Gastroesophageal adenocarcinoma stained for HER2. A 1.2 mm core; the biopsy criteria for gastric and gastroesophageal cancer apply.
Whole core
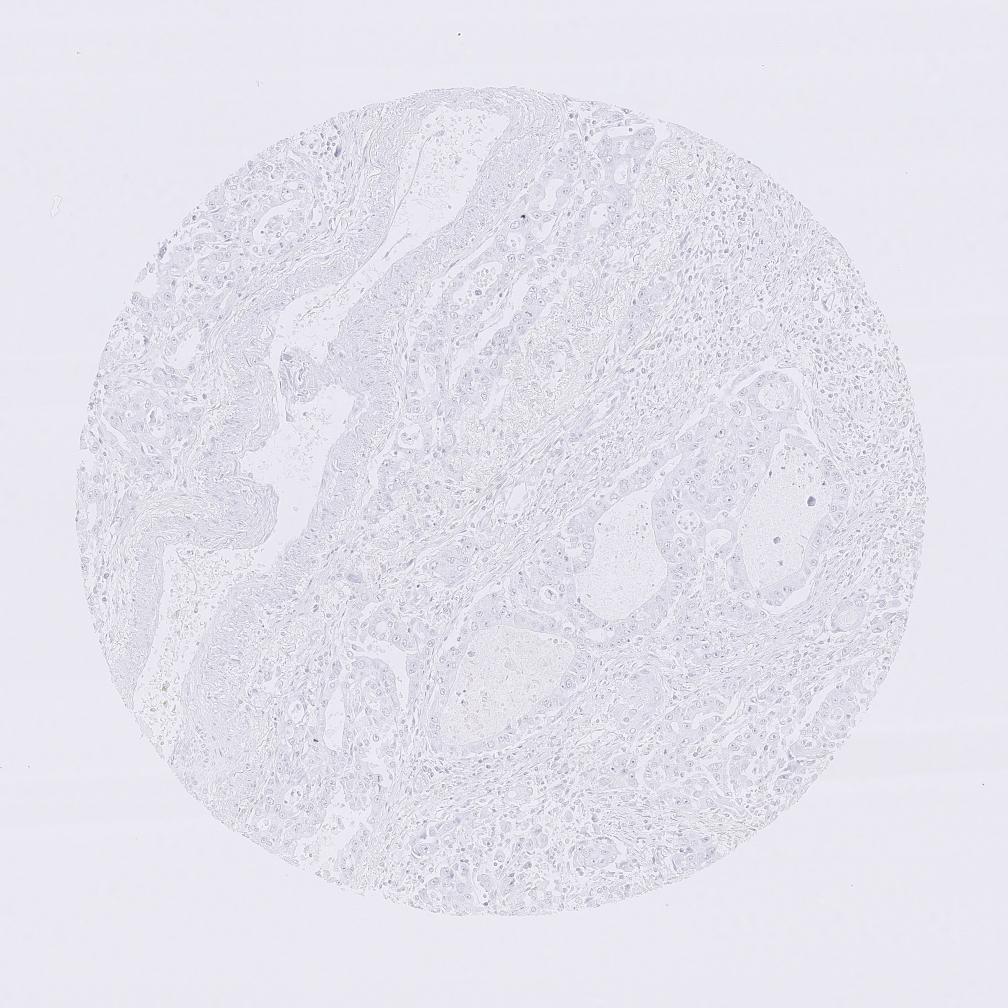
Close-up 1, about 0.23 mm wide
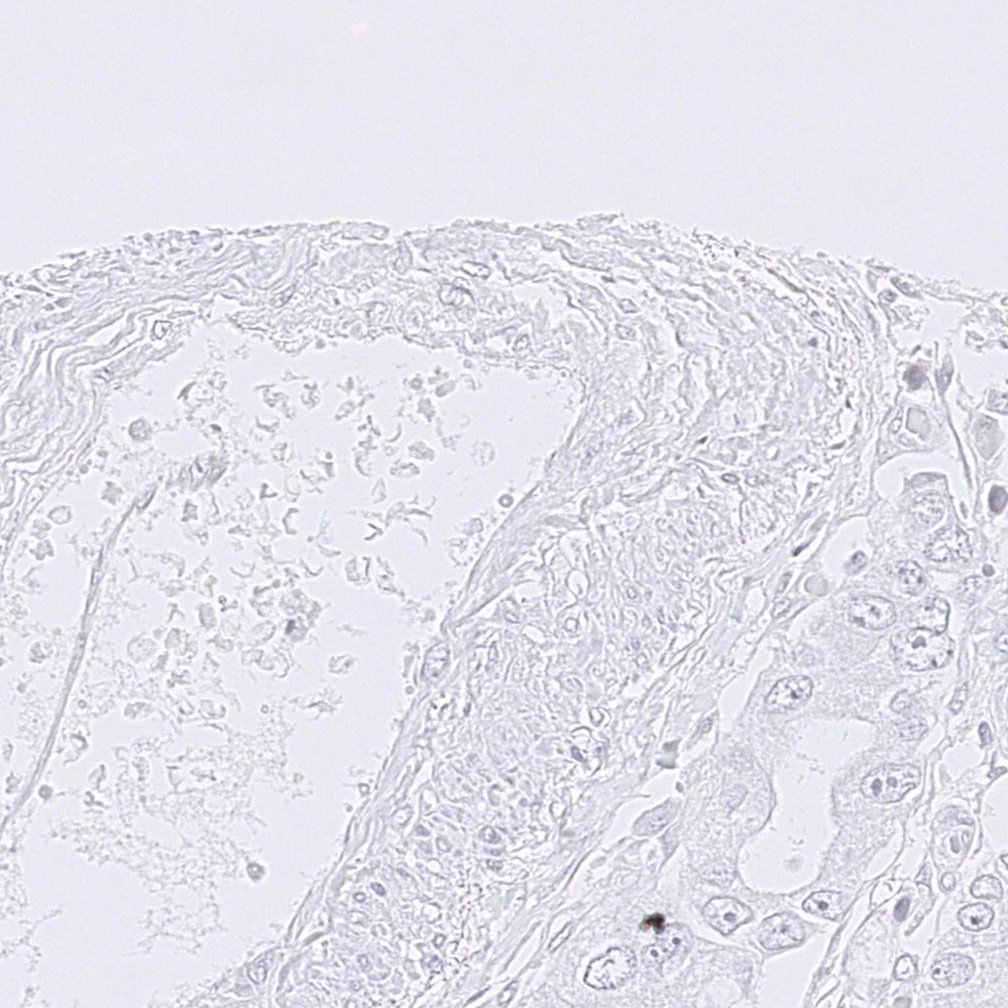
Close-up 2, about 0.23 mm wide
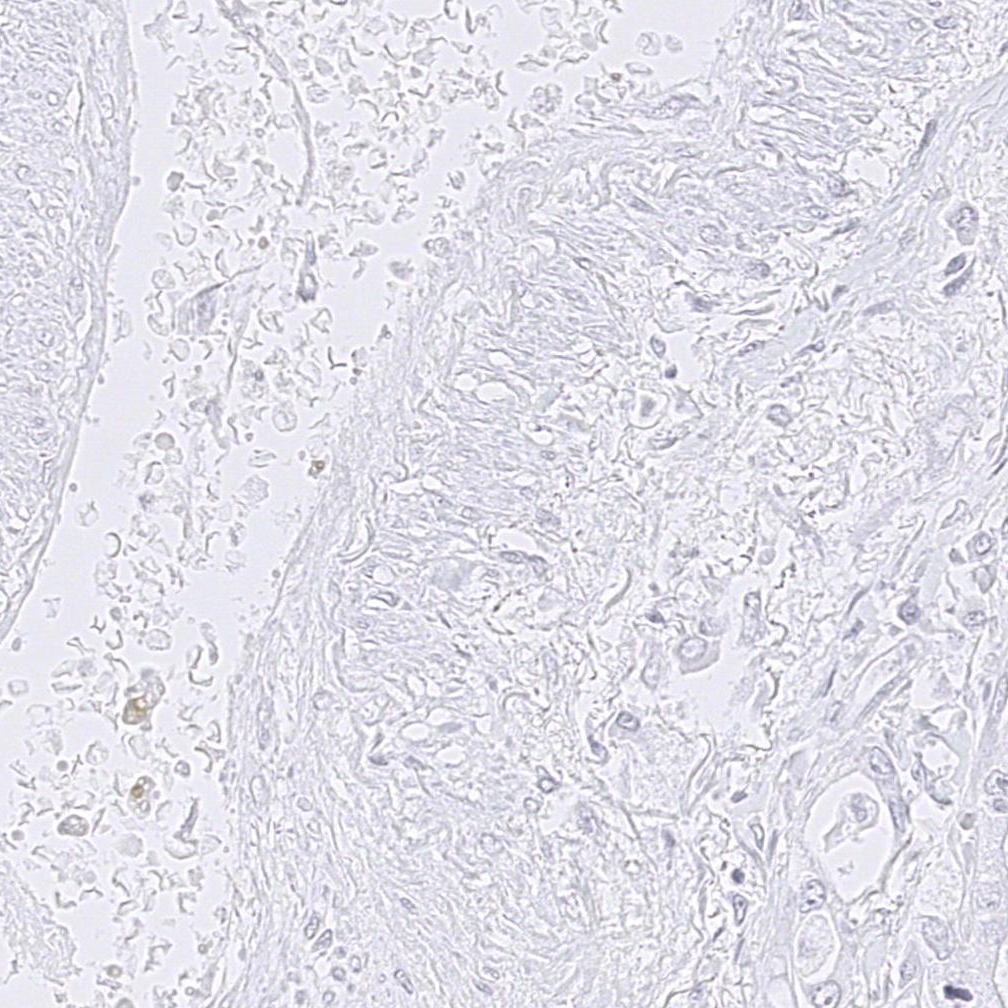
HER2 score: 0
Interpretation: negative